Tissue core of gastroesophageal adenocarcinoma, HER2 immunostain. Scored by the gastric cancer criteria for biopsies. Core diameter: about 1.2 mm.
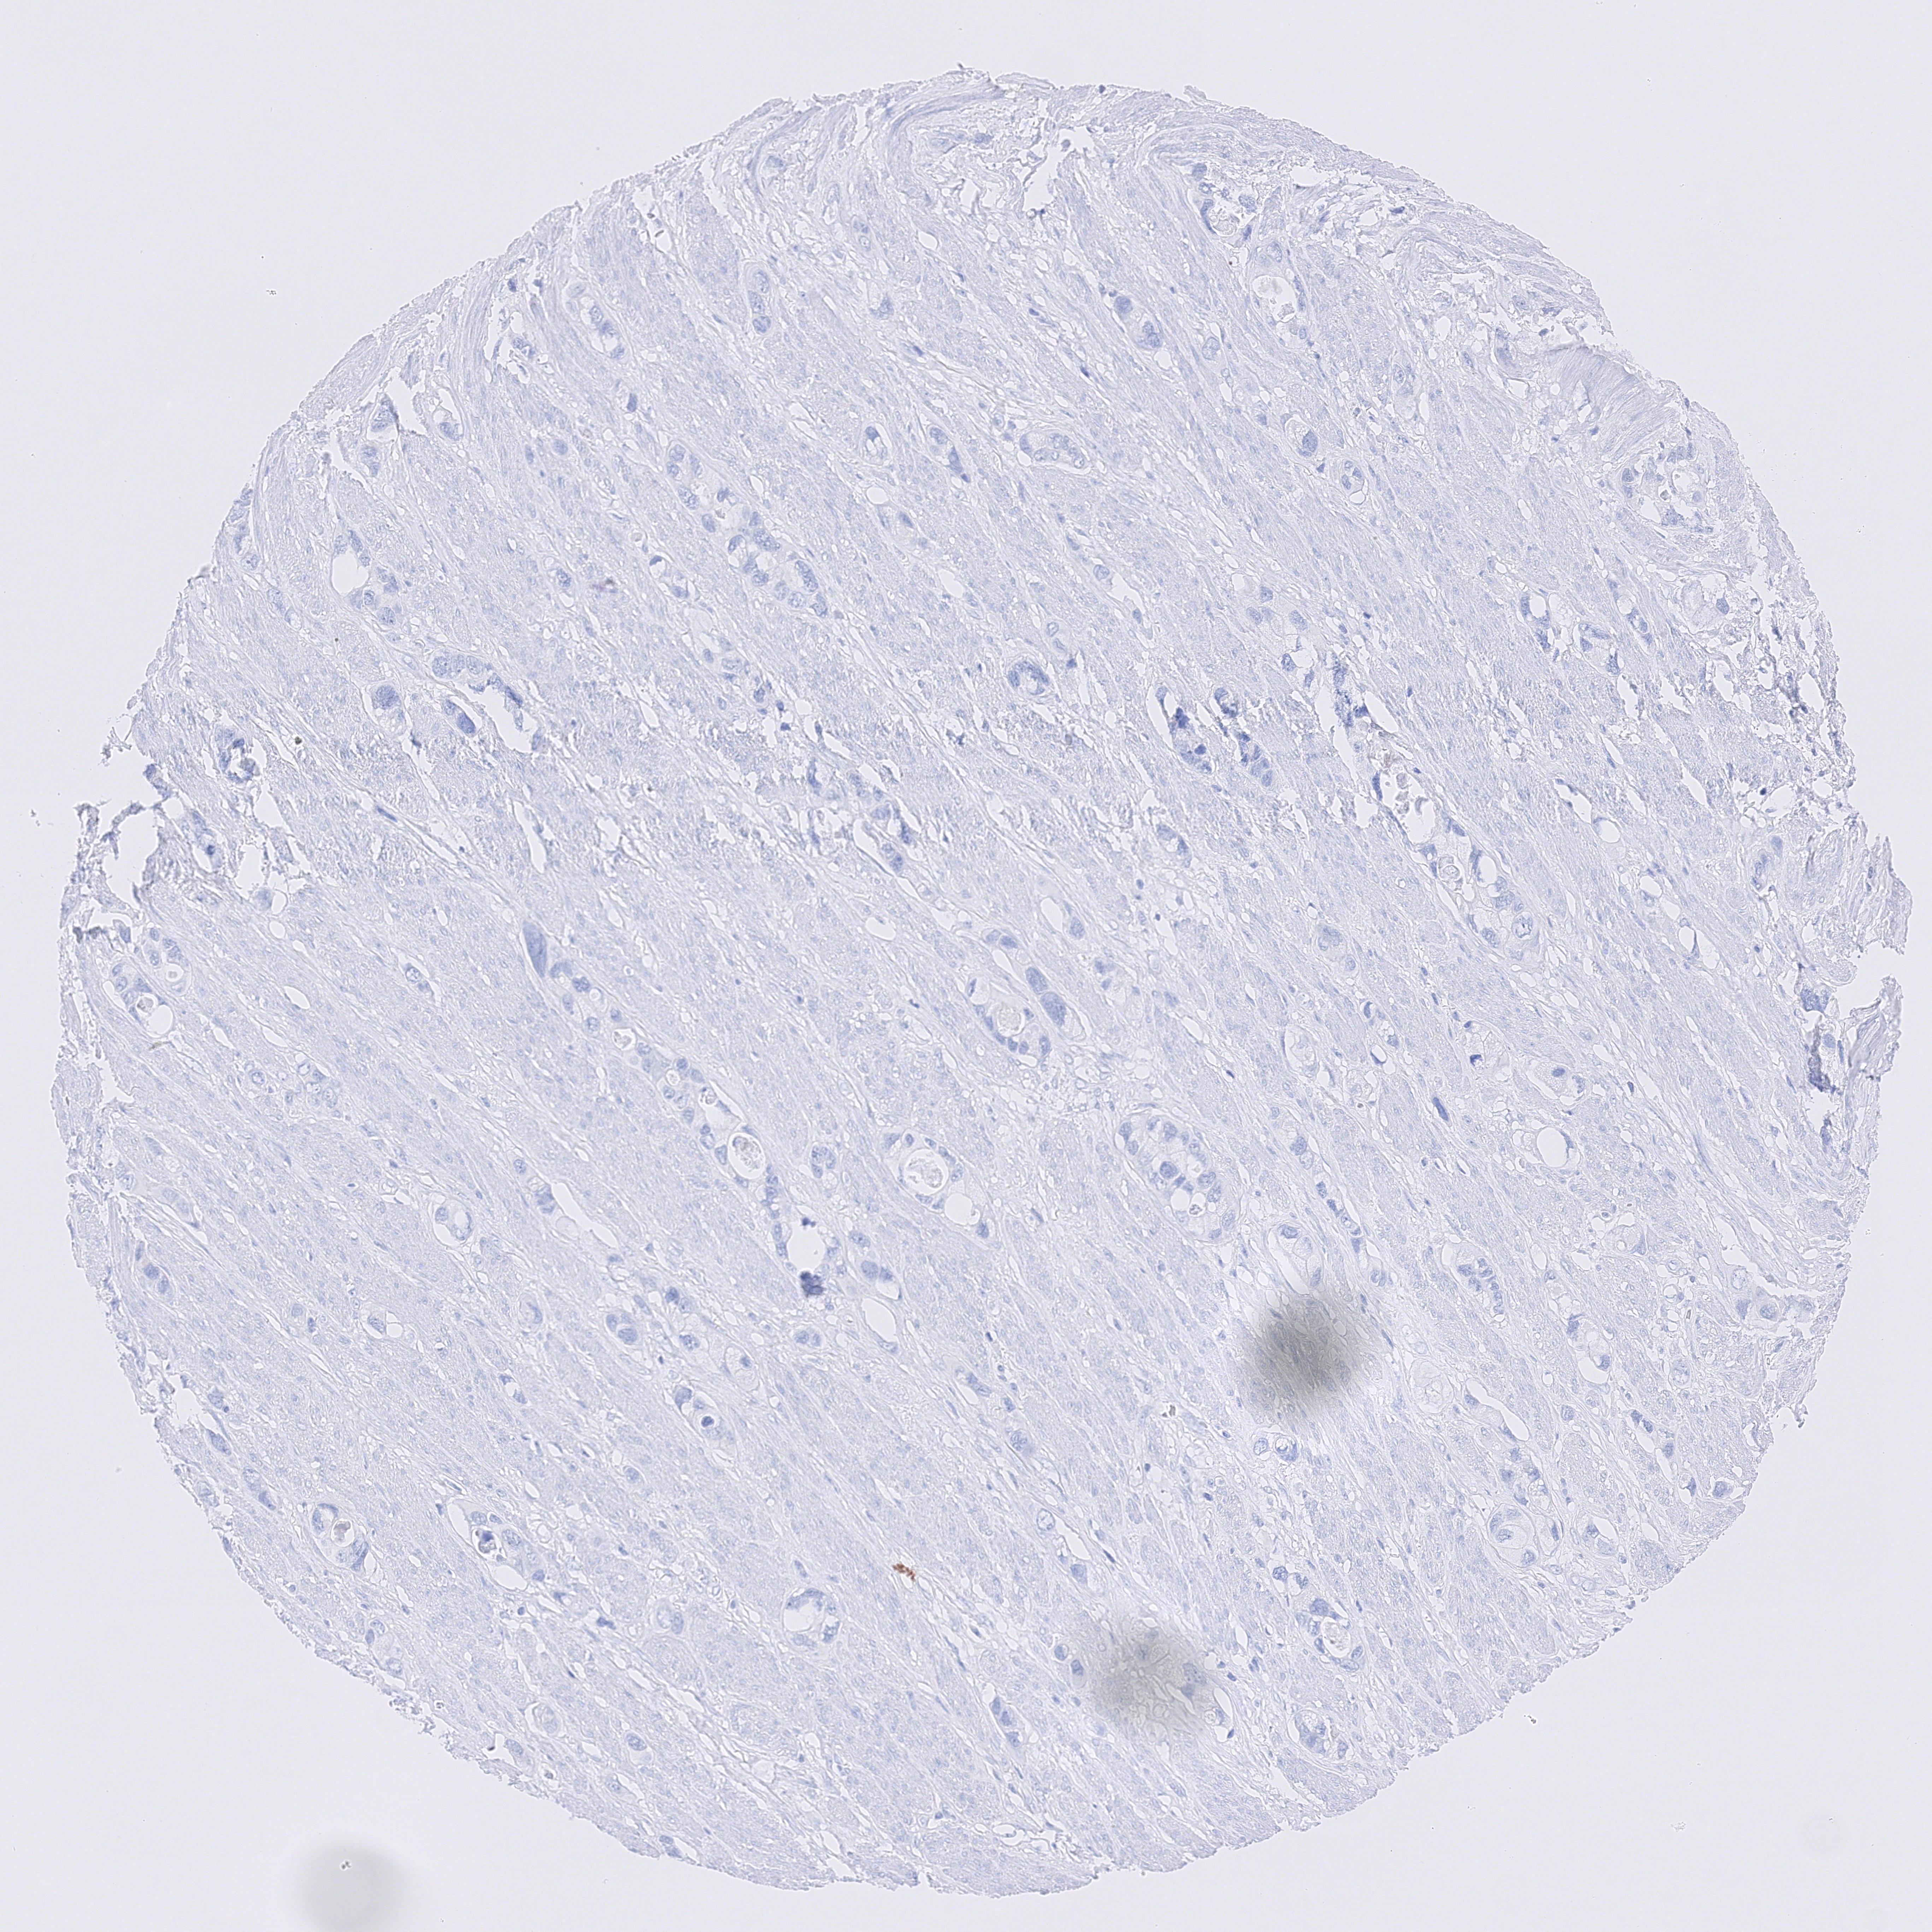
IHC score: 0
Interpretation: negative